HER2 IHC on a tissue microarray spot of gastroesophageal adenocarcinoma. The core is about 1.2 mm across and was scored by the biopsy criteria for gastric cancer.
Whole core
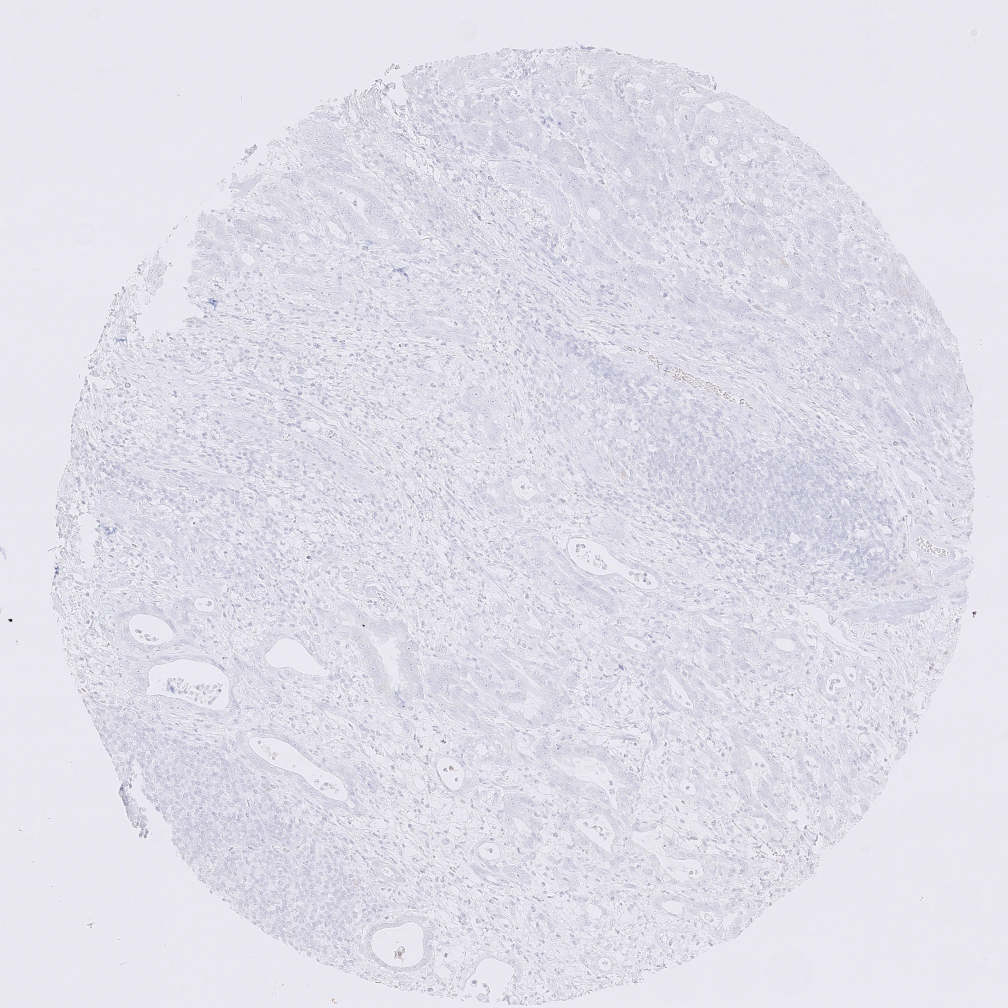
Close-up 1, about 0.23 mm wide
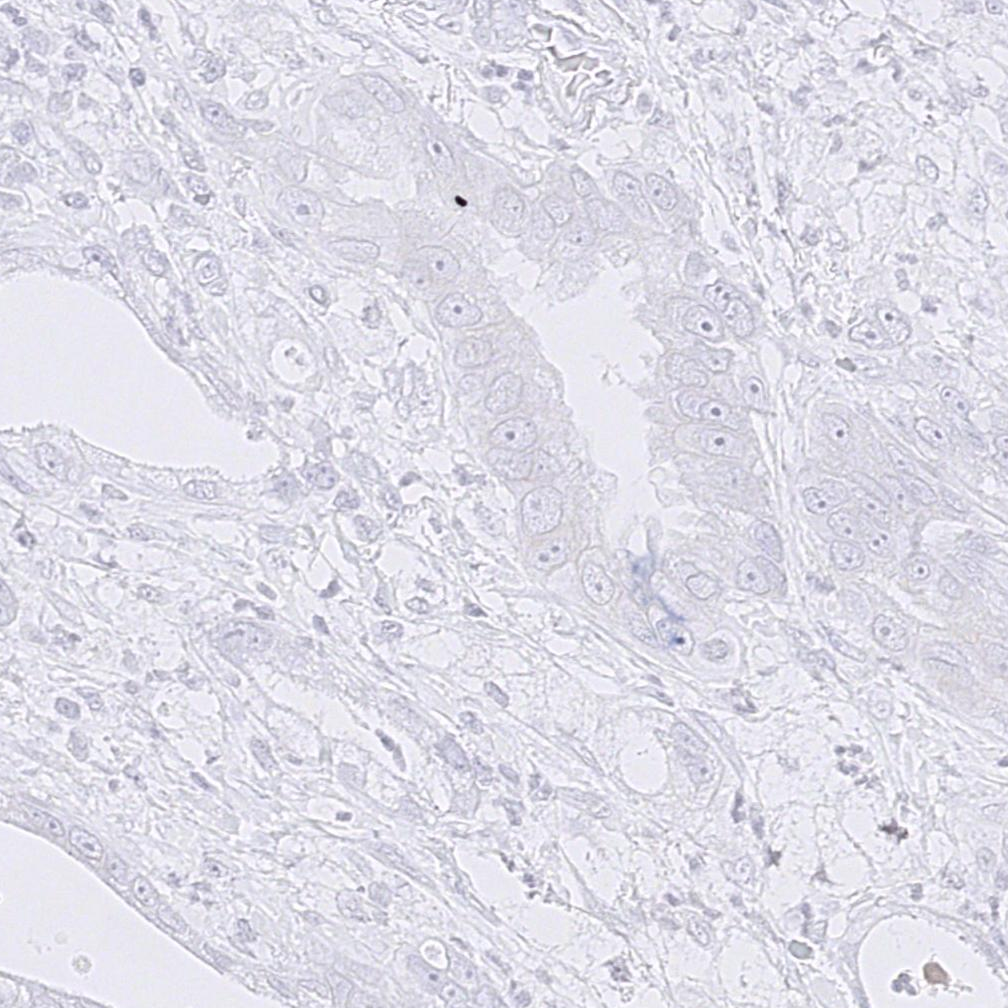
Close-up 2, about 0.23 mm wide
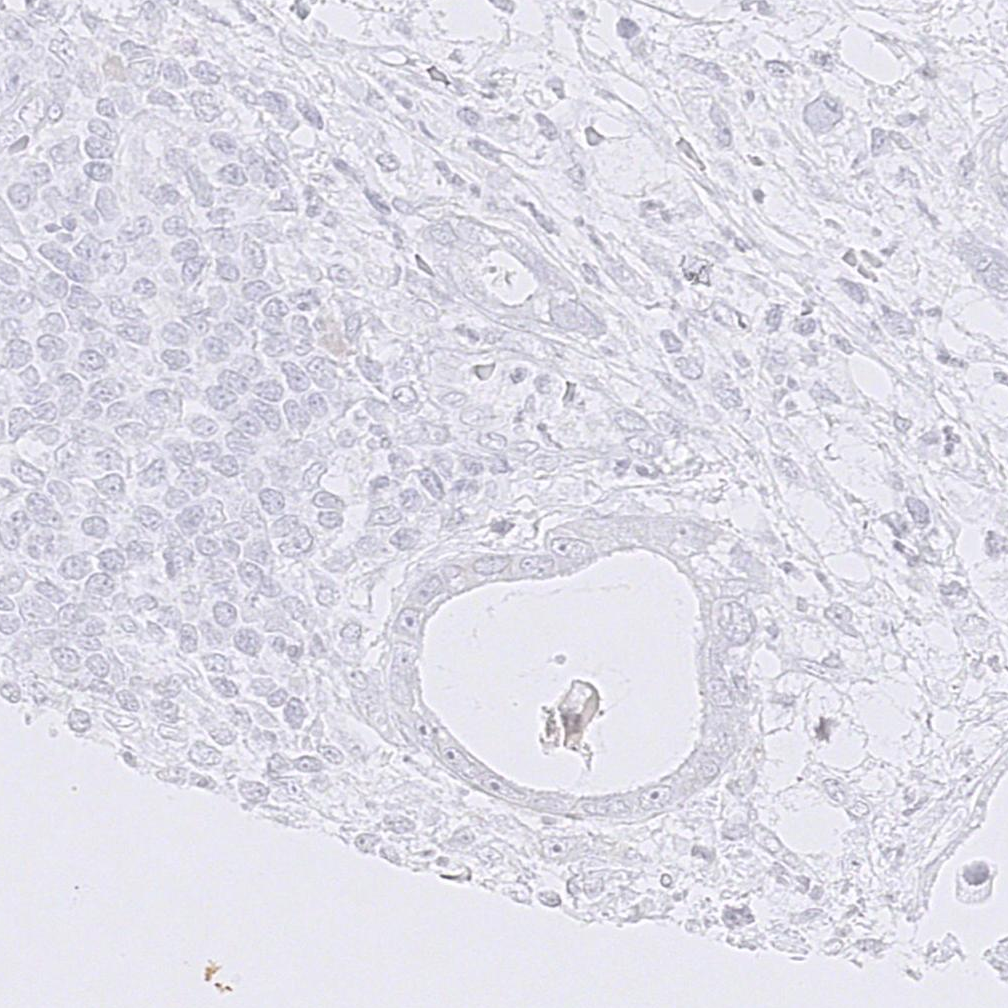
HER2 score: 0
Interpretation: negative